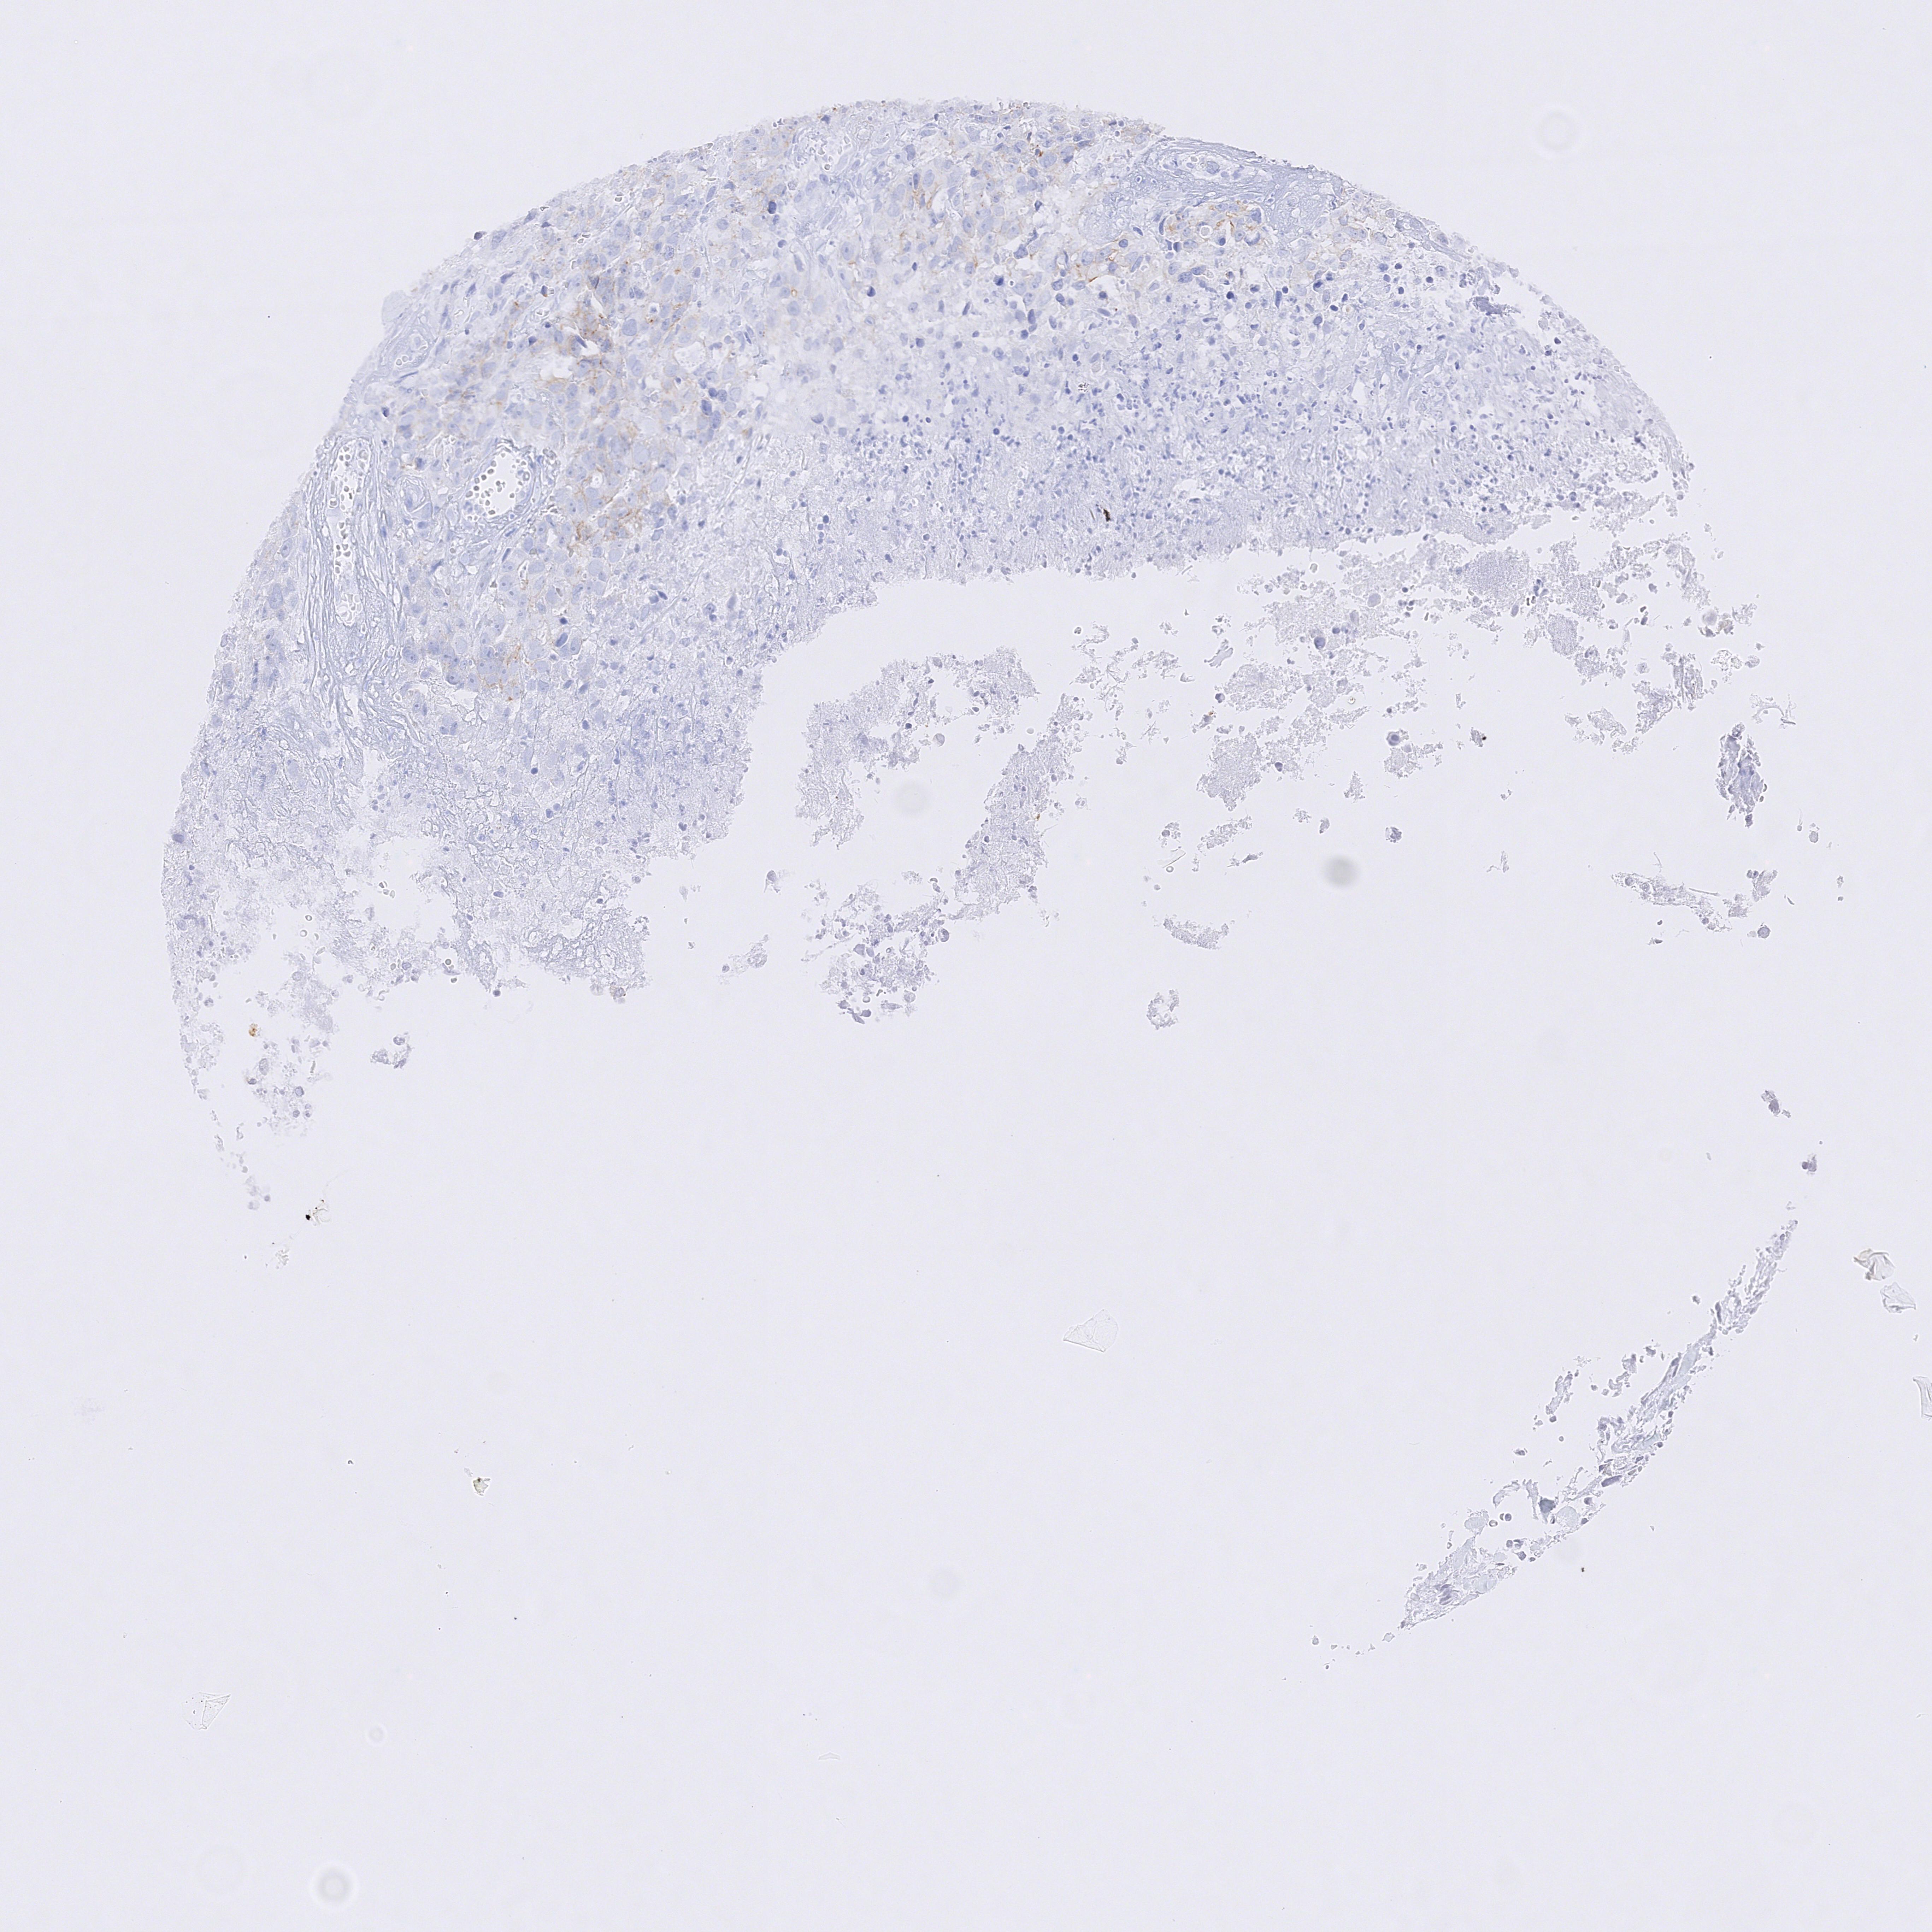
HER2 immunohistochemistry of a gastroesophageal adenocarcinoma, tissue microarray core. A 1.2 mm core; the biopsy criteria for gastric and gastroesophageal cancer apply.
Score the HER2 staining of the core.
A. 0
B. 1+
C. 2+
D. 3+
C. 2+
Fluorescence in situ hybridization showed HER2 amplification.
The final HER2 status is positive.